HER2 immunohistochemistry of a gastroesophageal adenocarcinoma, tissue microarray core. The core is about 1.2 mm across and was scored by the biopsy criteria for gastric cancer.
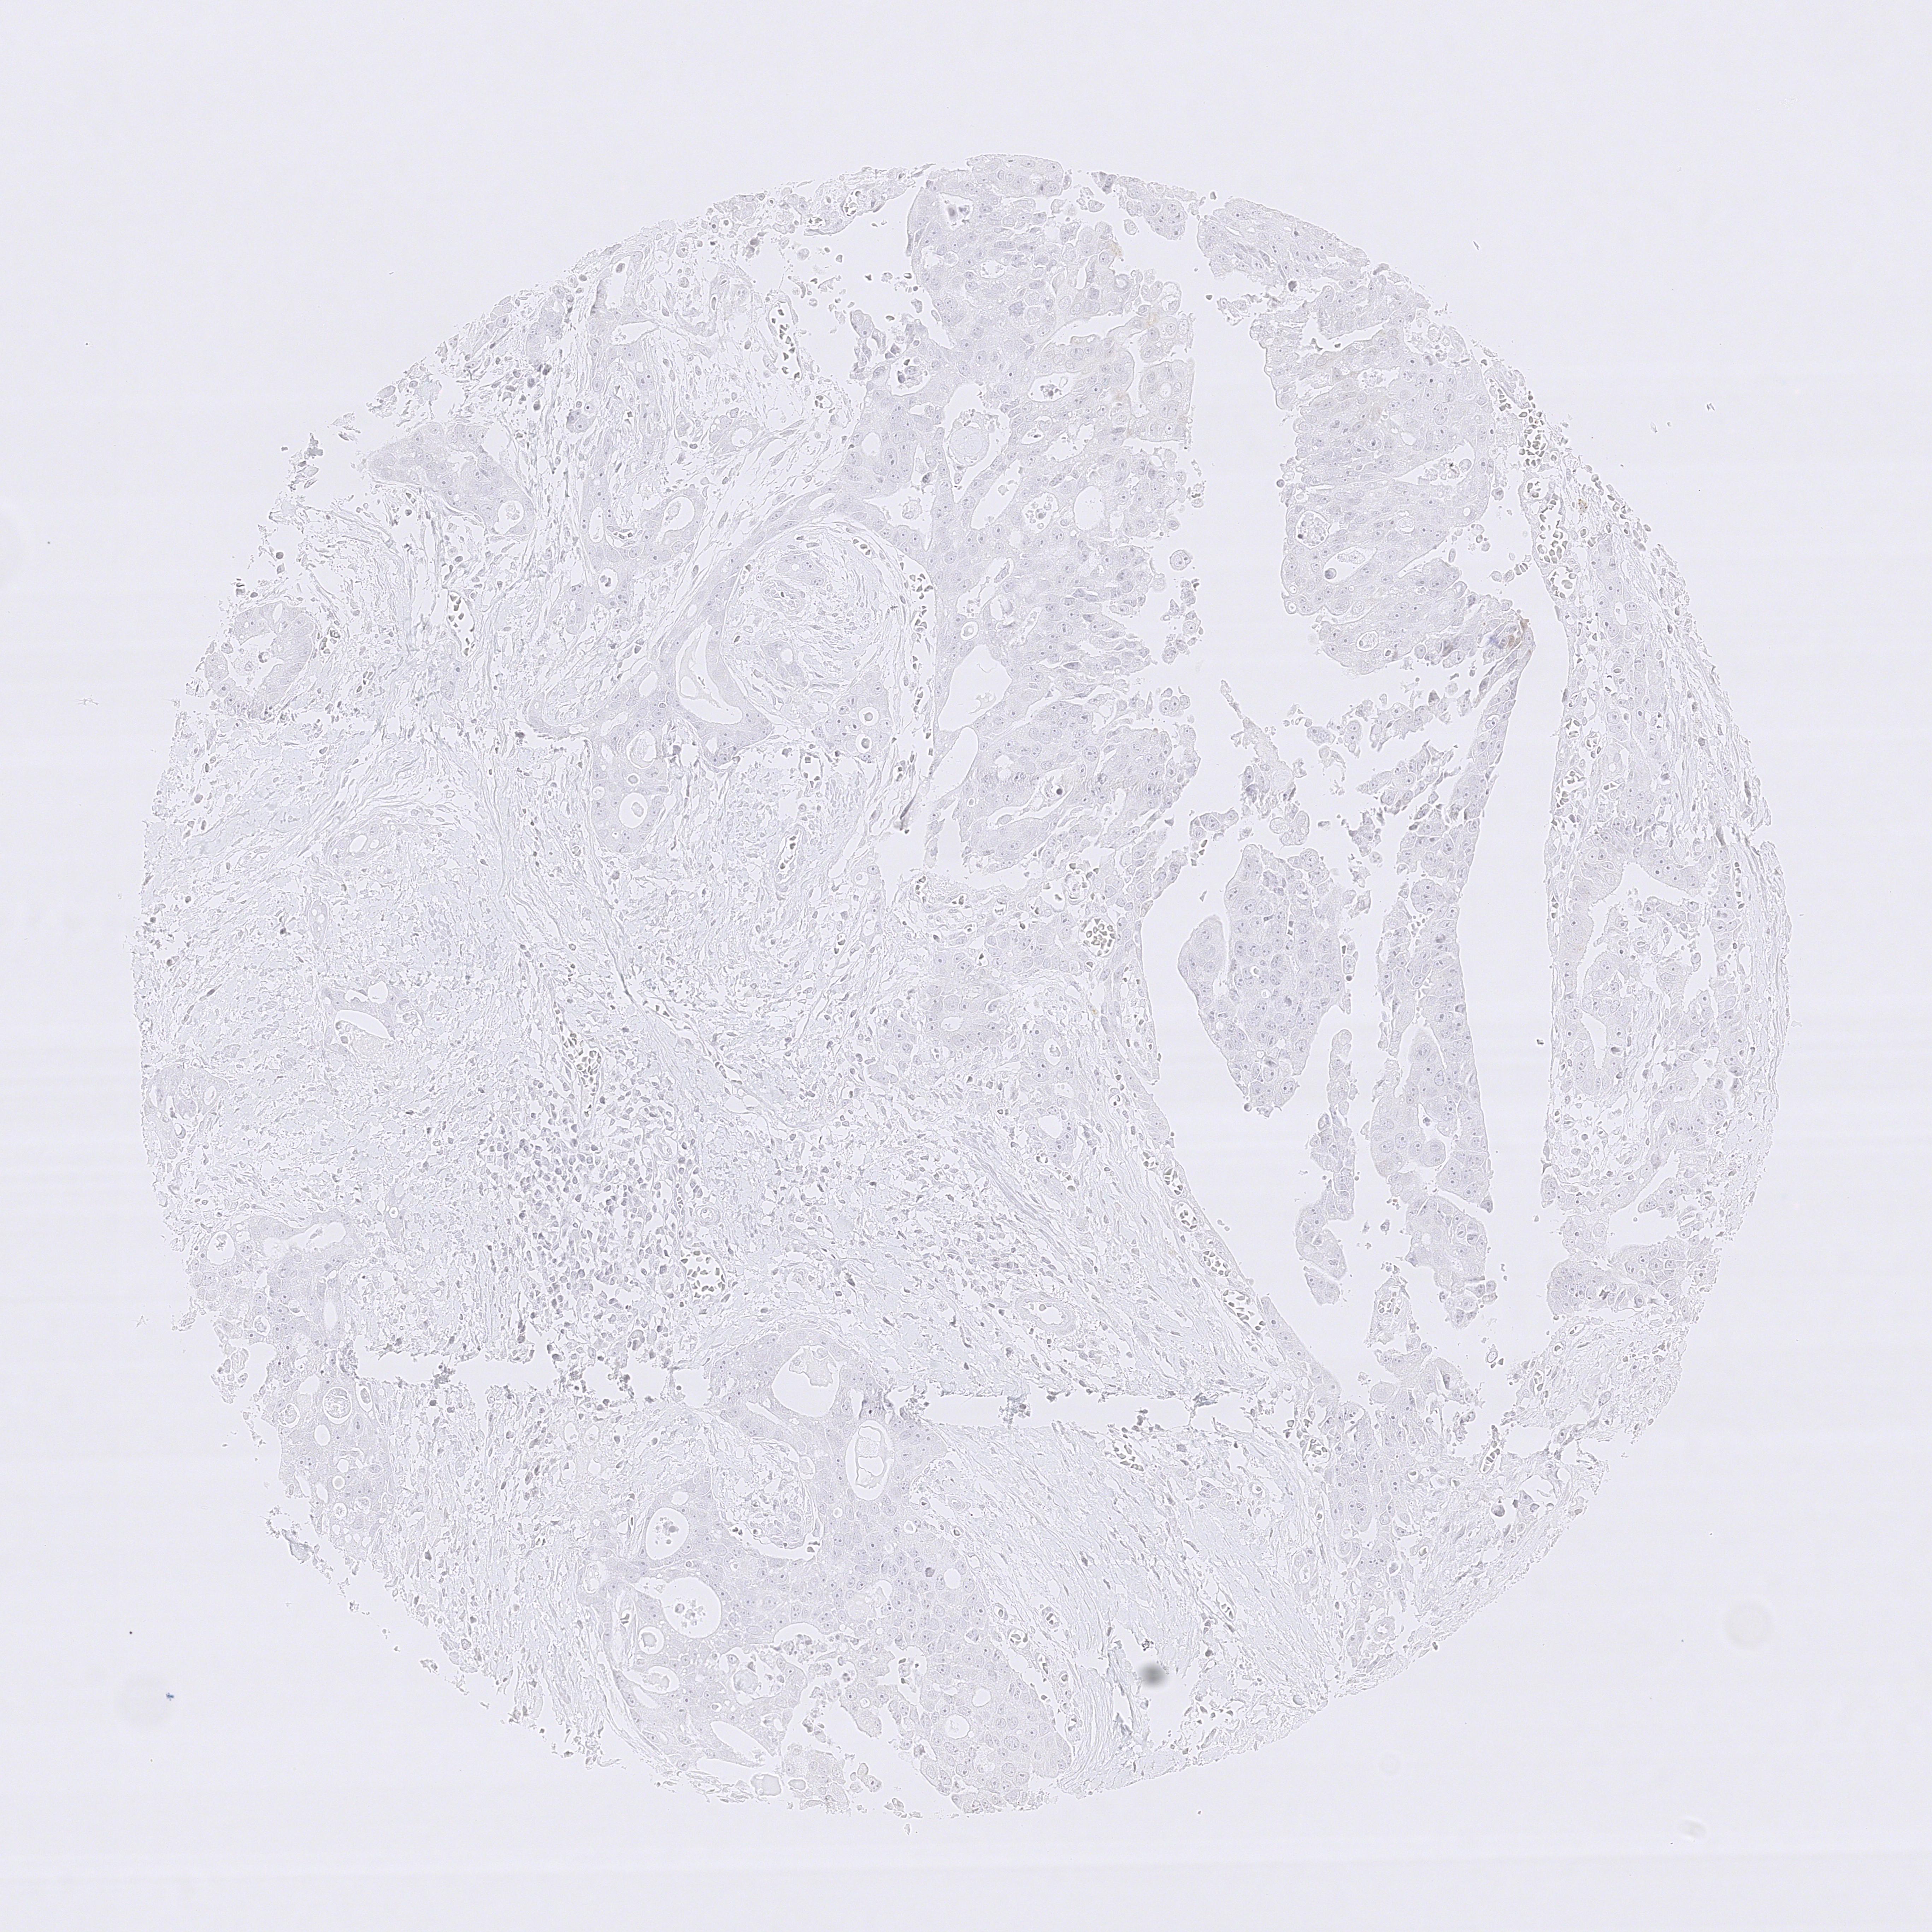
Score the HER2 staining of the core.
Negative for HER2 by immunohistochemistry (score 0).